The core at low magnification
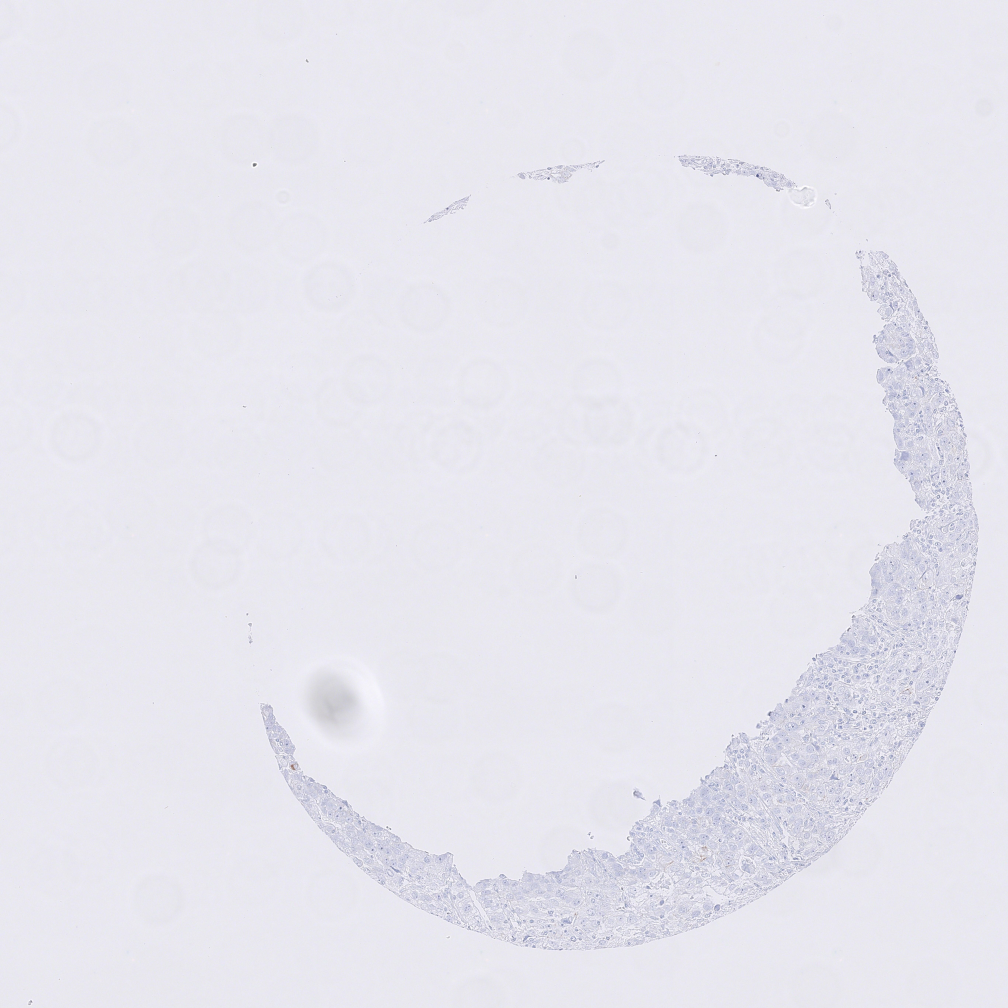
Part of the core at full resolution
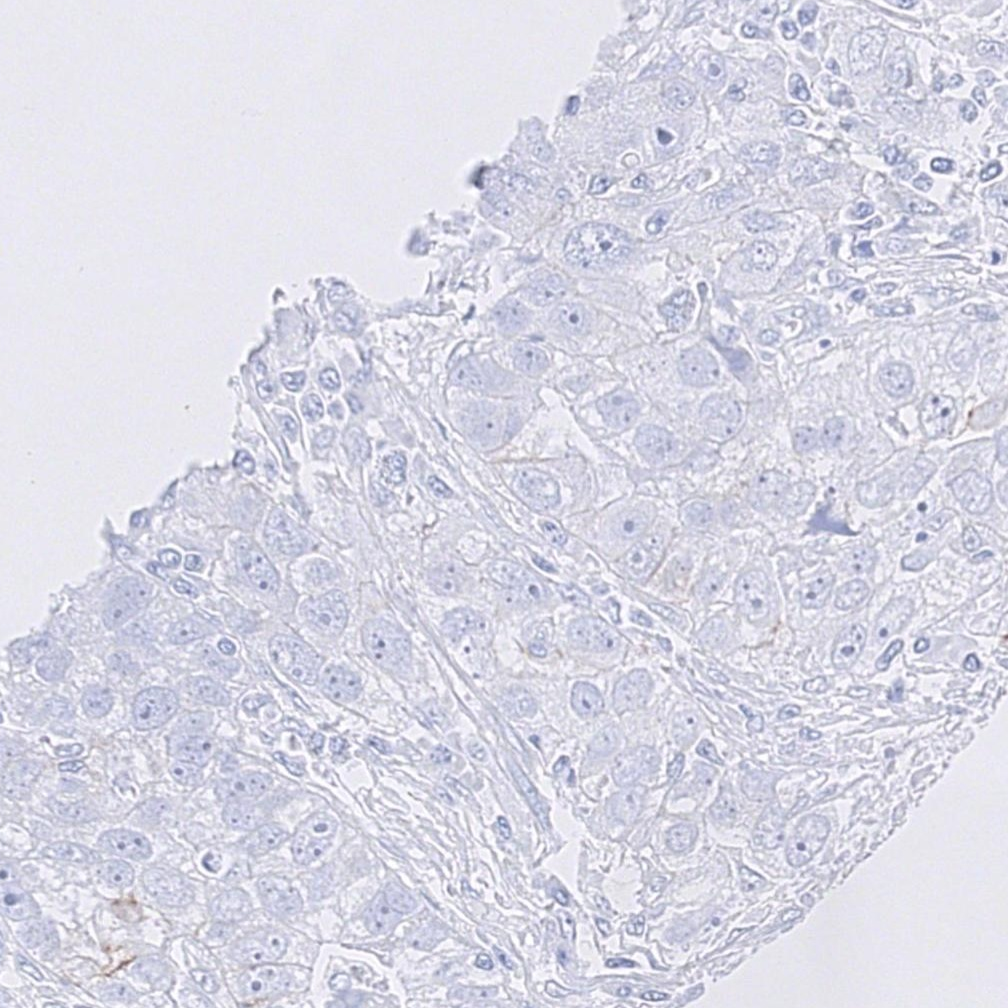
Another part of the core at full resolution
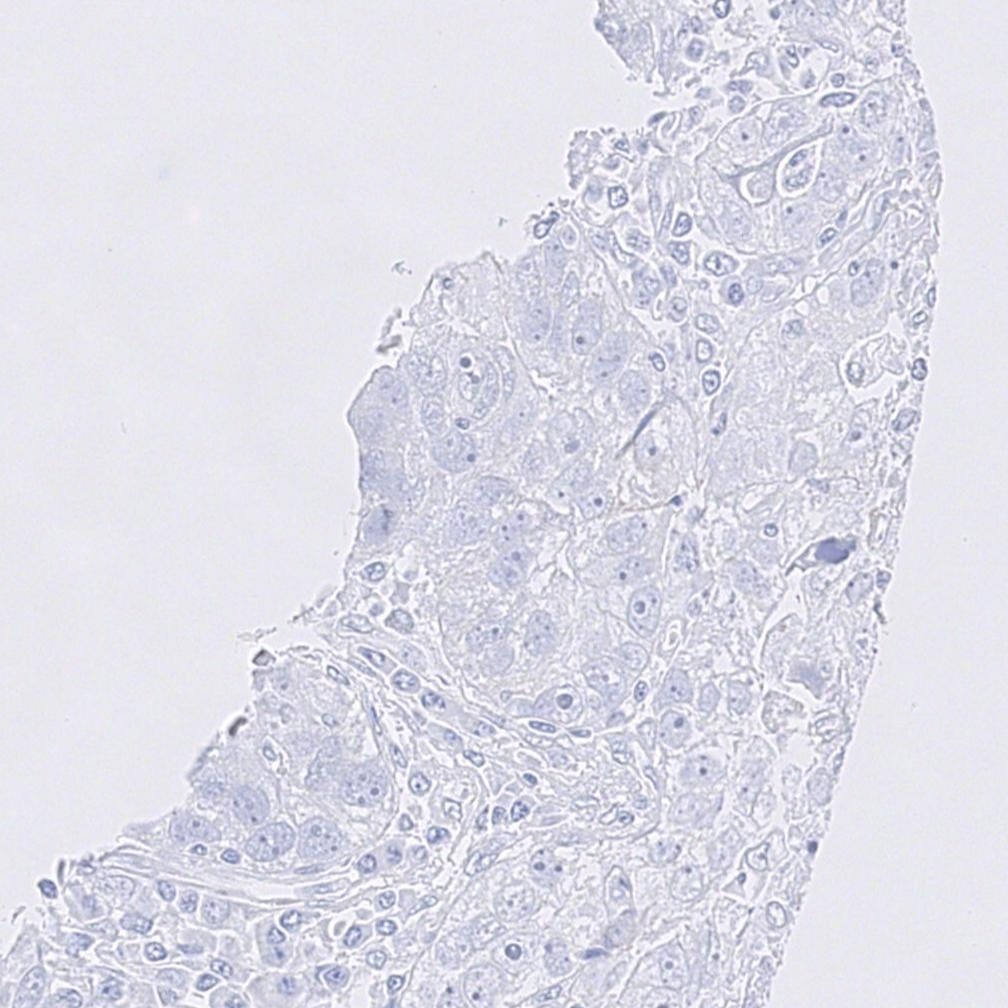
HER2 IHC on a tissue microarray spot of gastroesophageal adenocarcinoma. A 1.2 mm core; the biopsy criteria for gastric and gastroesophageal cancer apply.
HER2 score 1+, negative.